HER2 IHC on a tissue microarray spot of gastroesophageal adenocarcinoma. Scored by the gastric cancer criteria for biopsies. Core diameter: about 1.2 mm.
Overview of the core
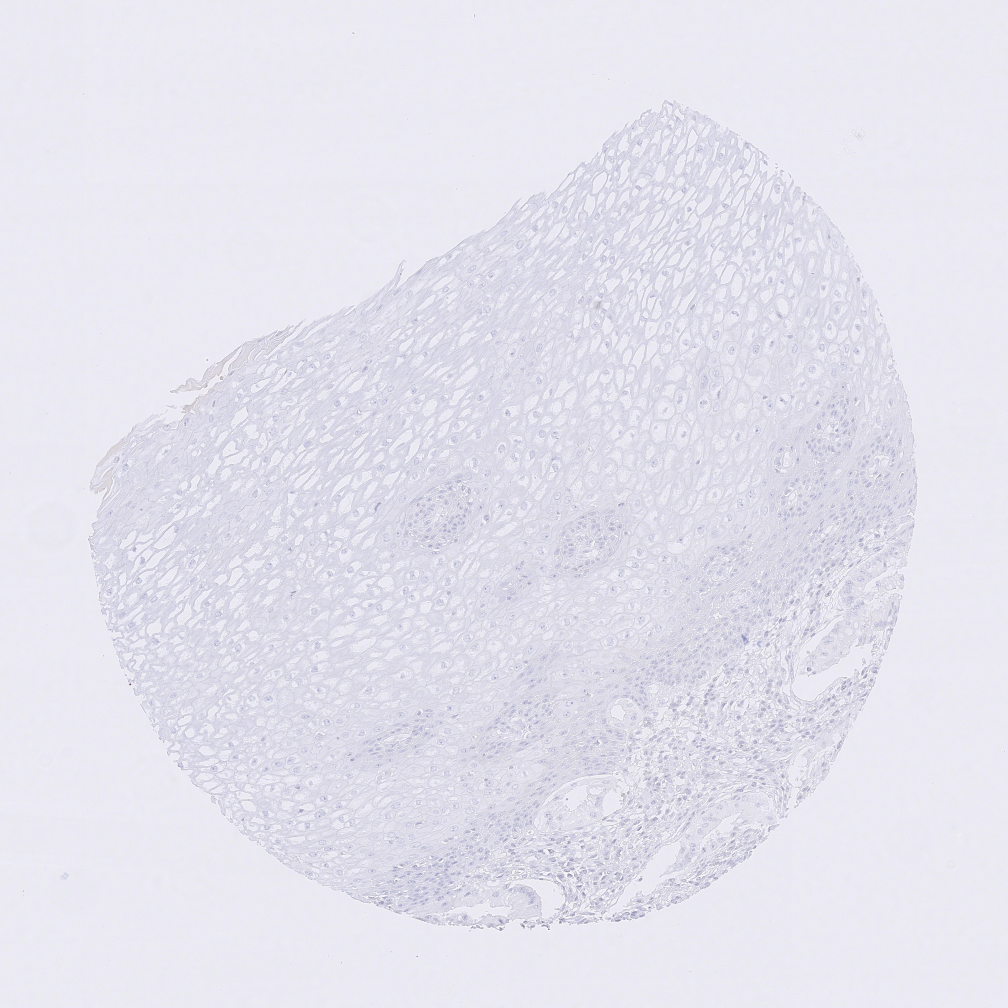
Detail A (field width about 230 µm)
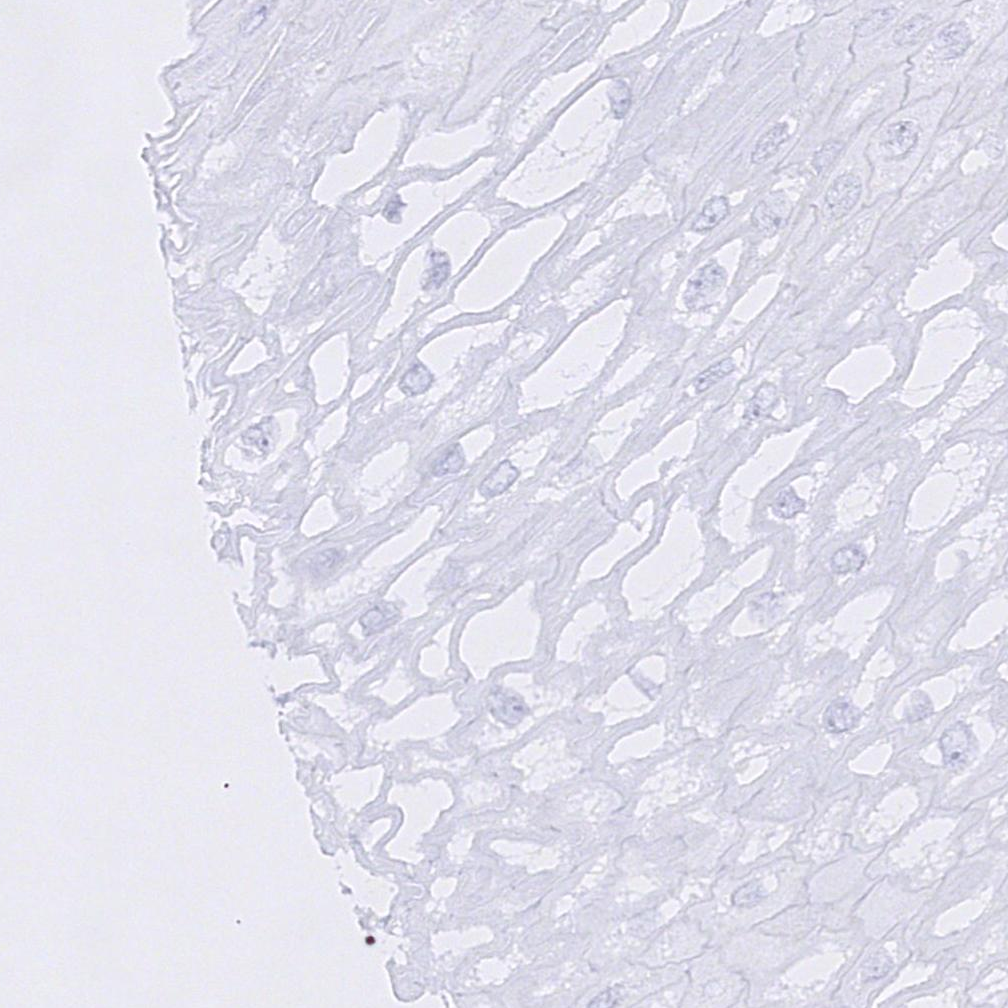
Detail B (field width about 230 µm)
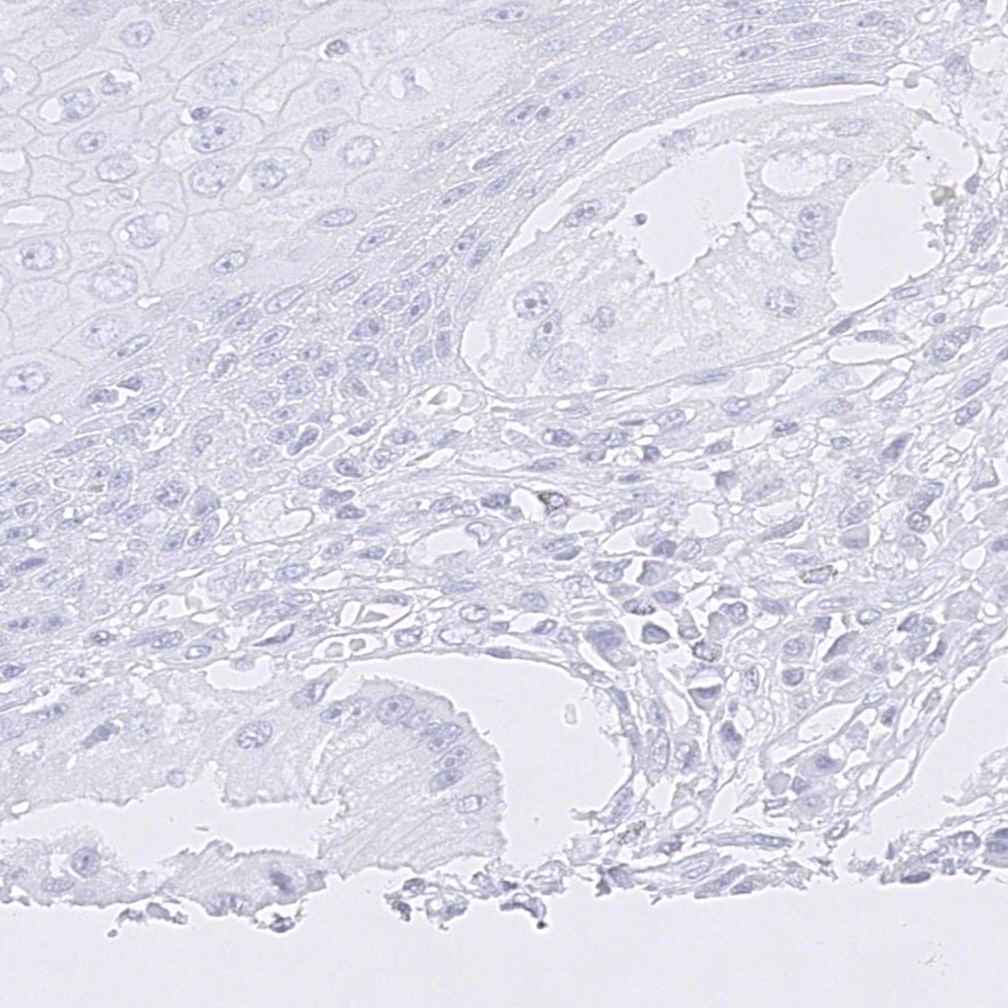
IHC score: 0
Interpretation: negative